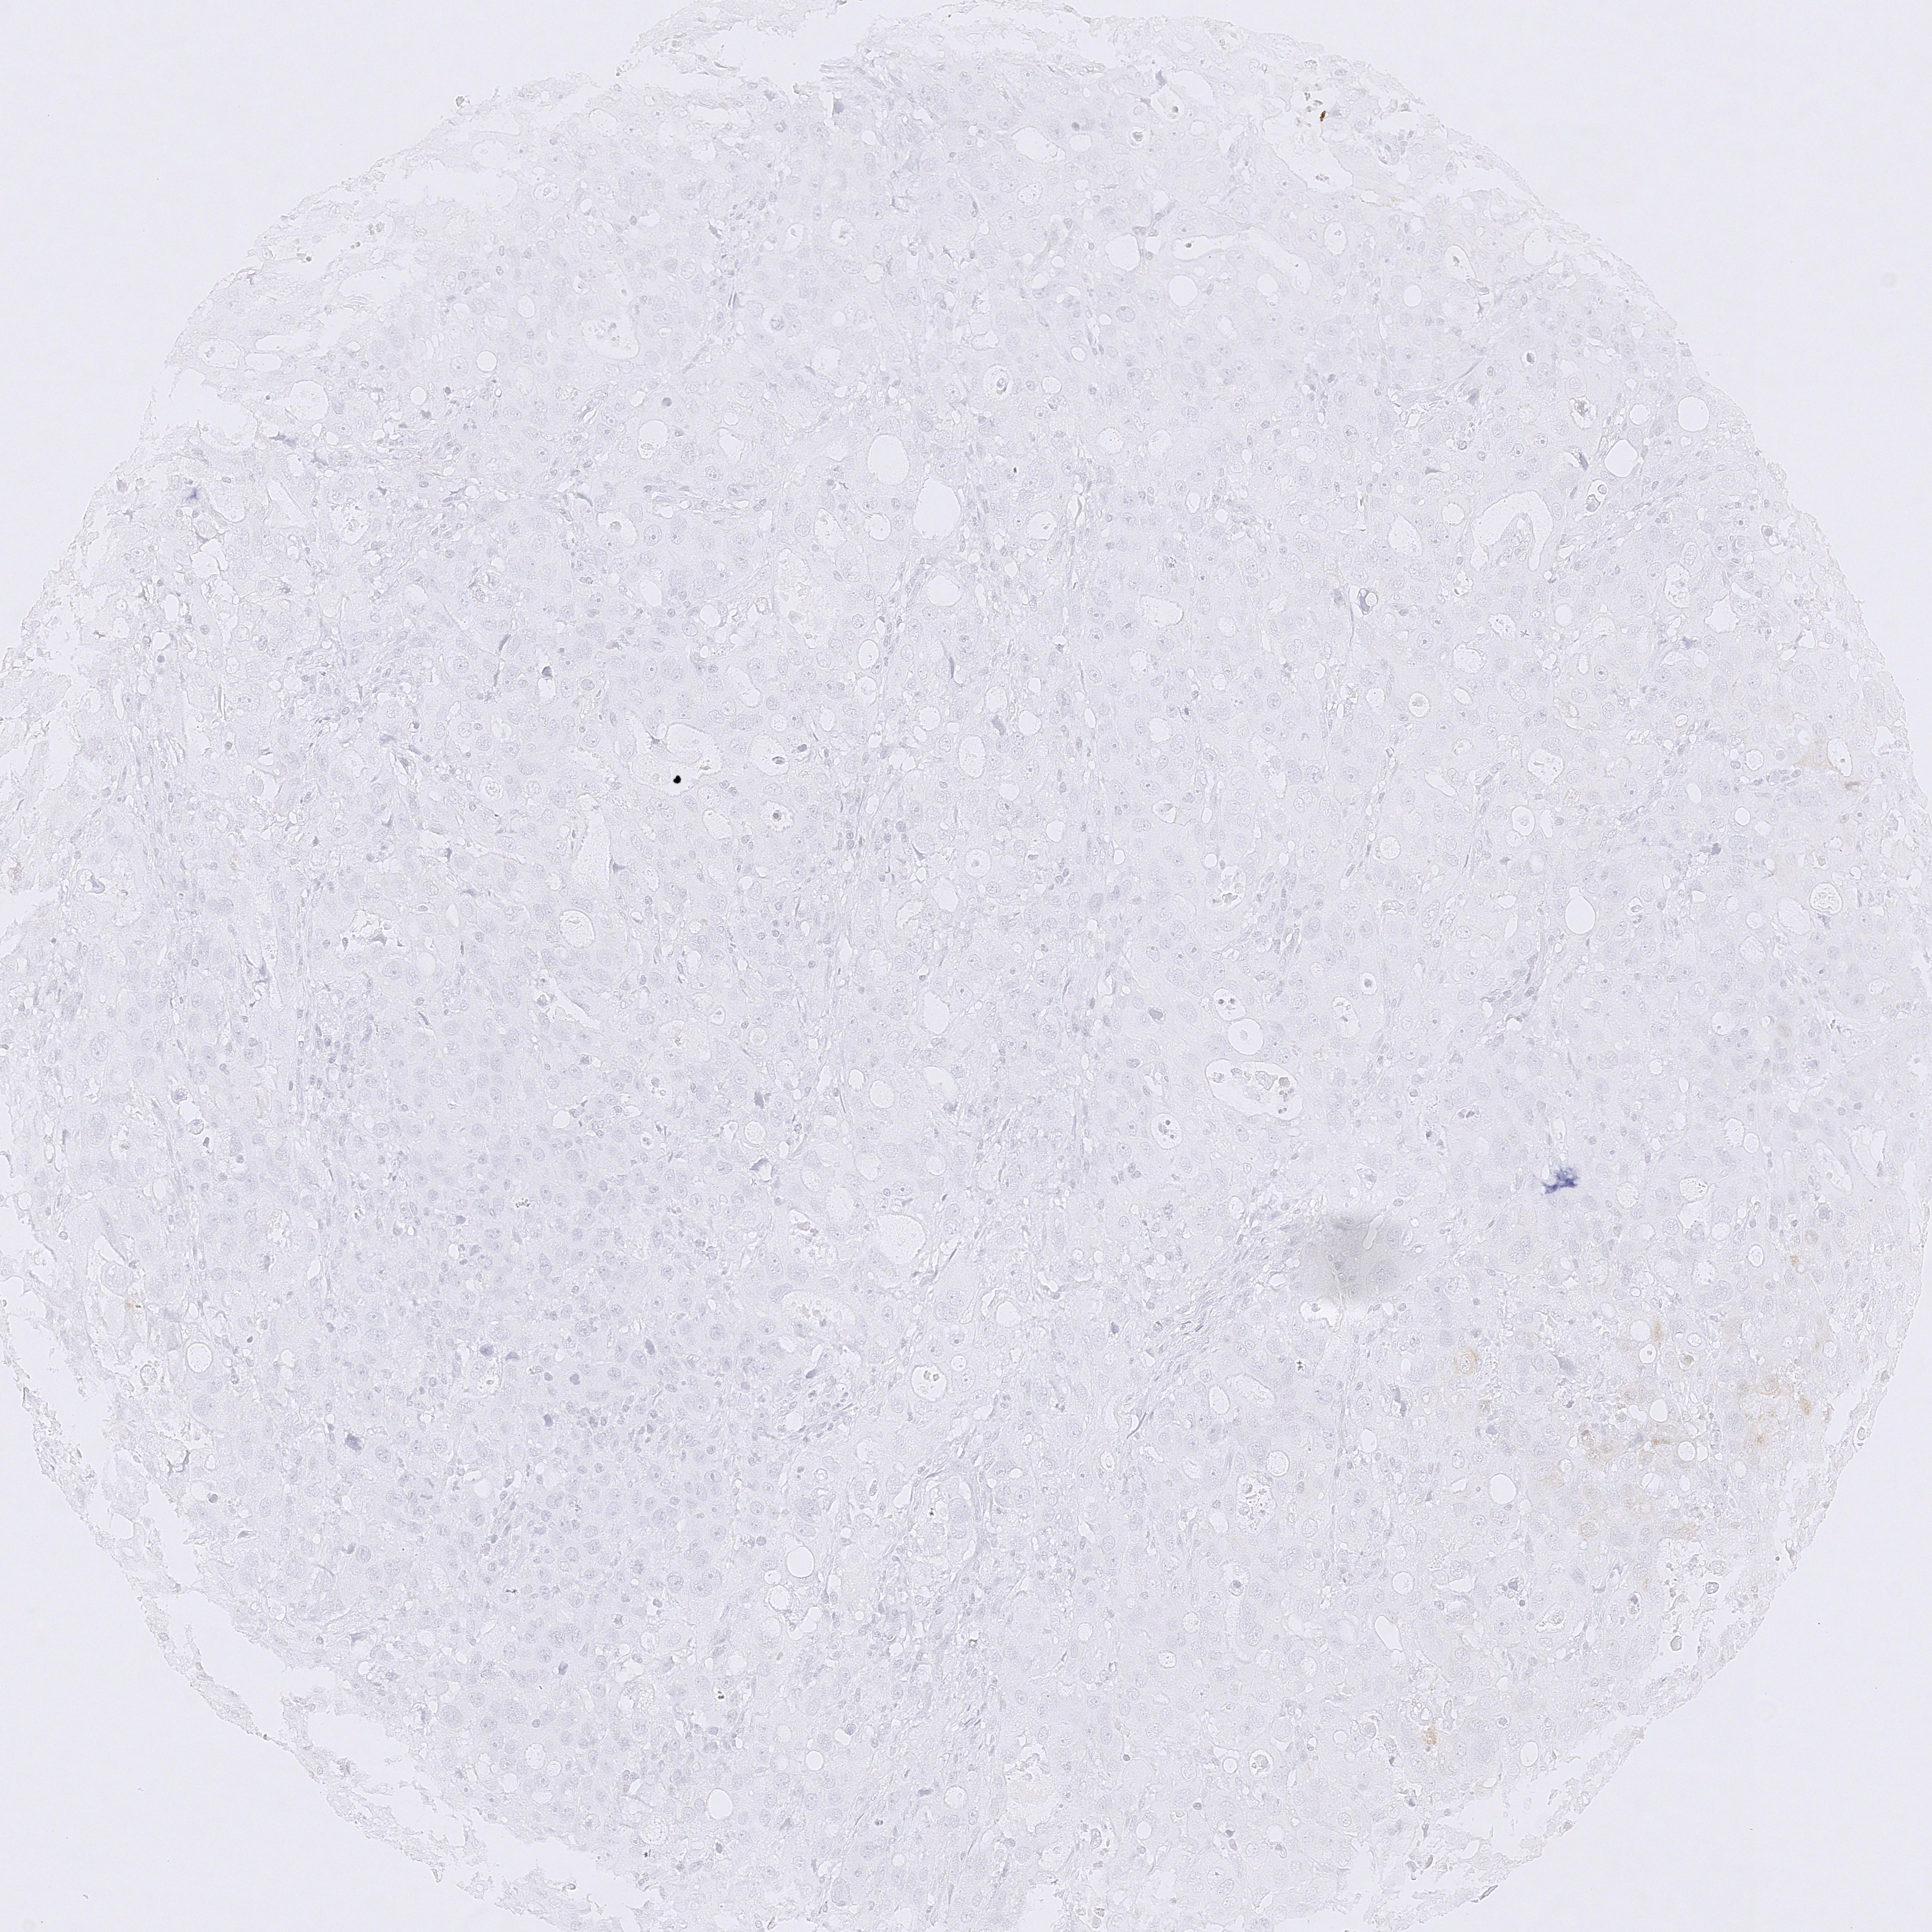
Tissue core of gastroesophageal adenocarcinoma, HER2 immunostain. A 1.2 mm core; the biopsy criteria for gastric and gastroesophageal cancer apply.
{"her2_score": "0", "interpretation": "negative"}